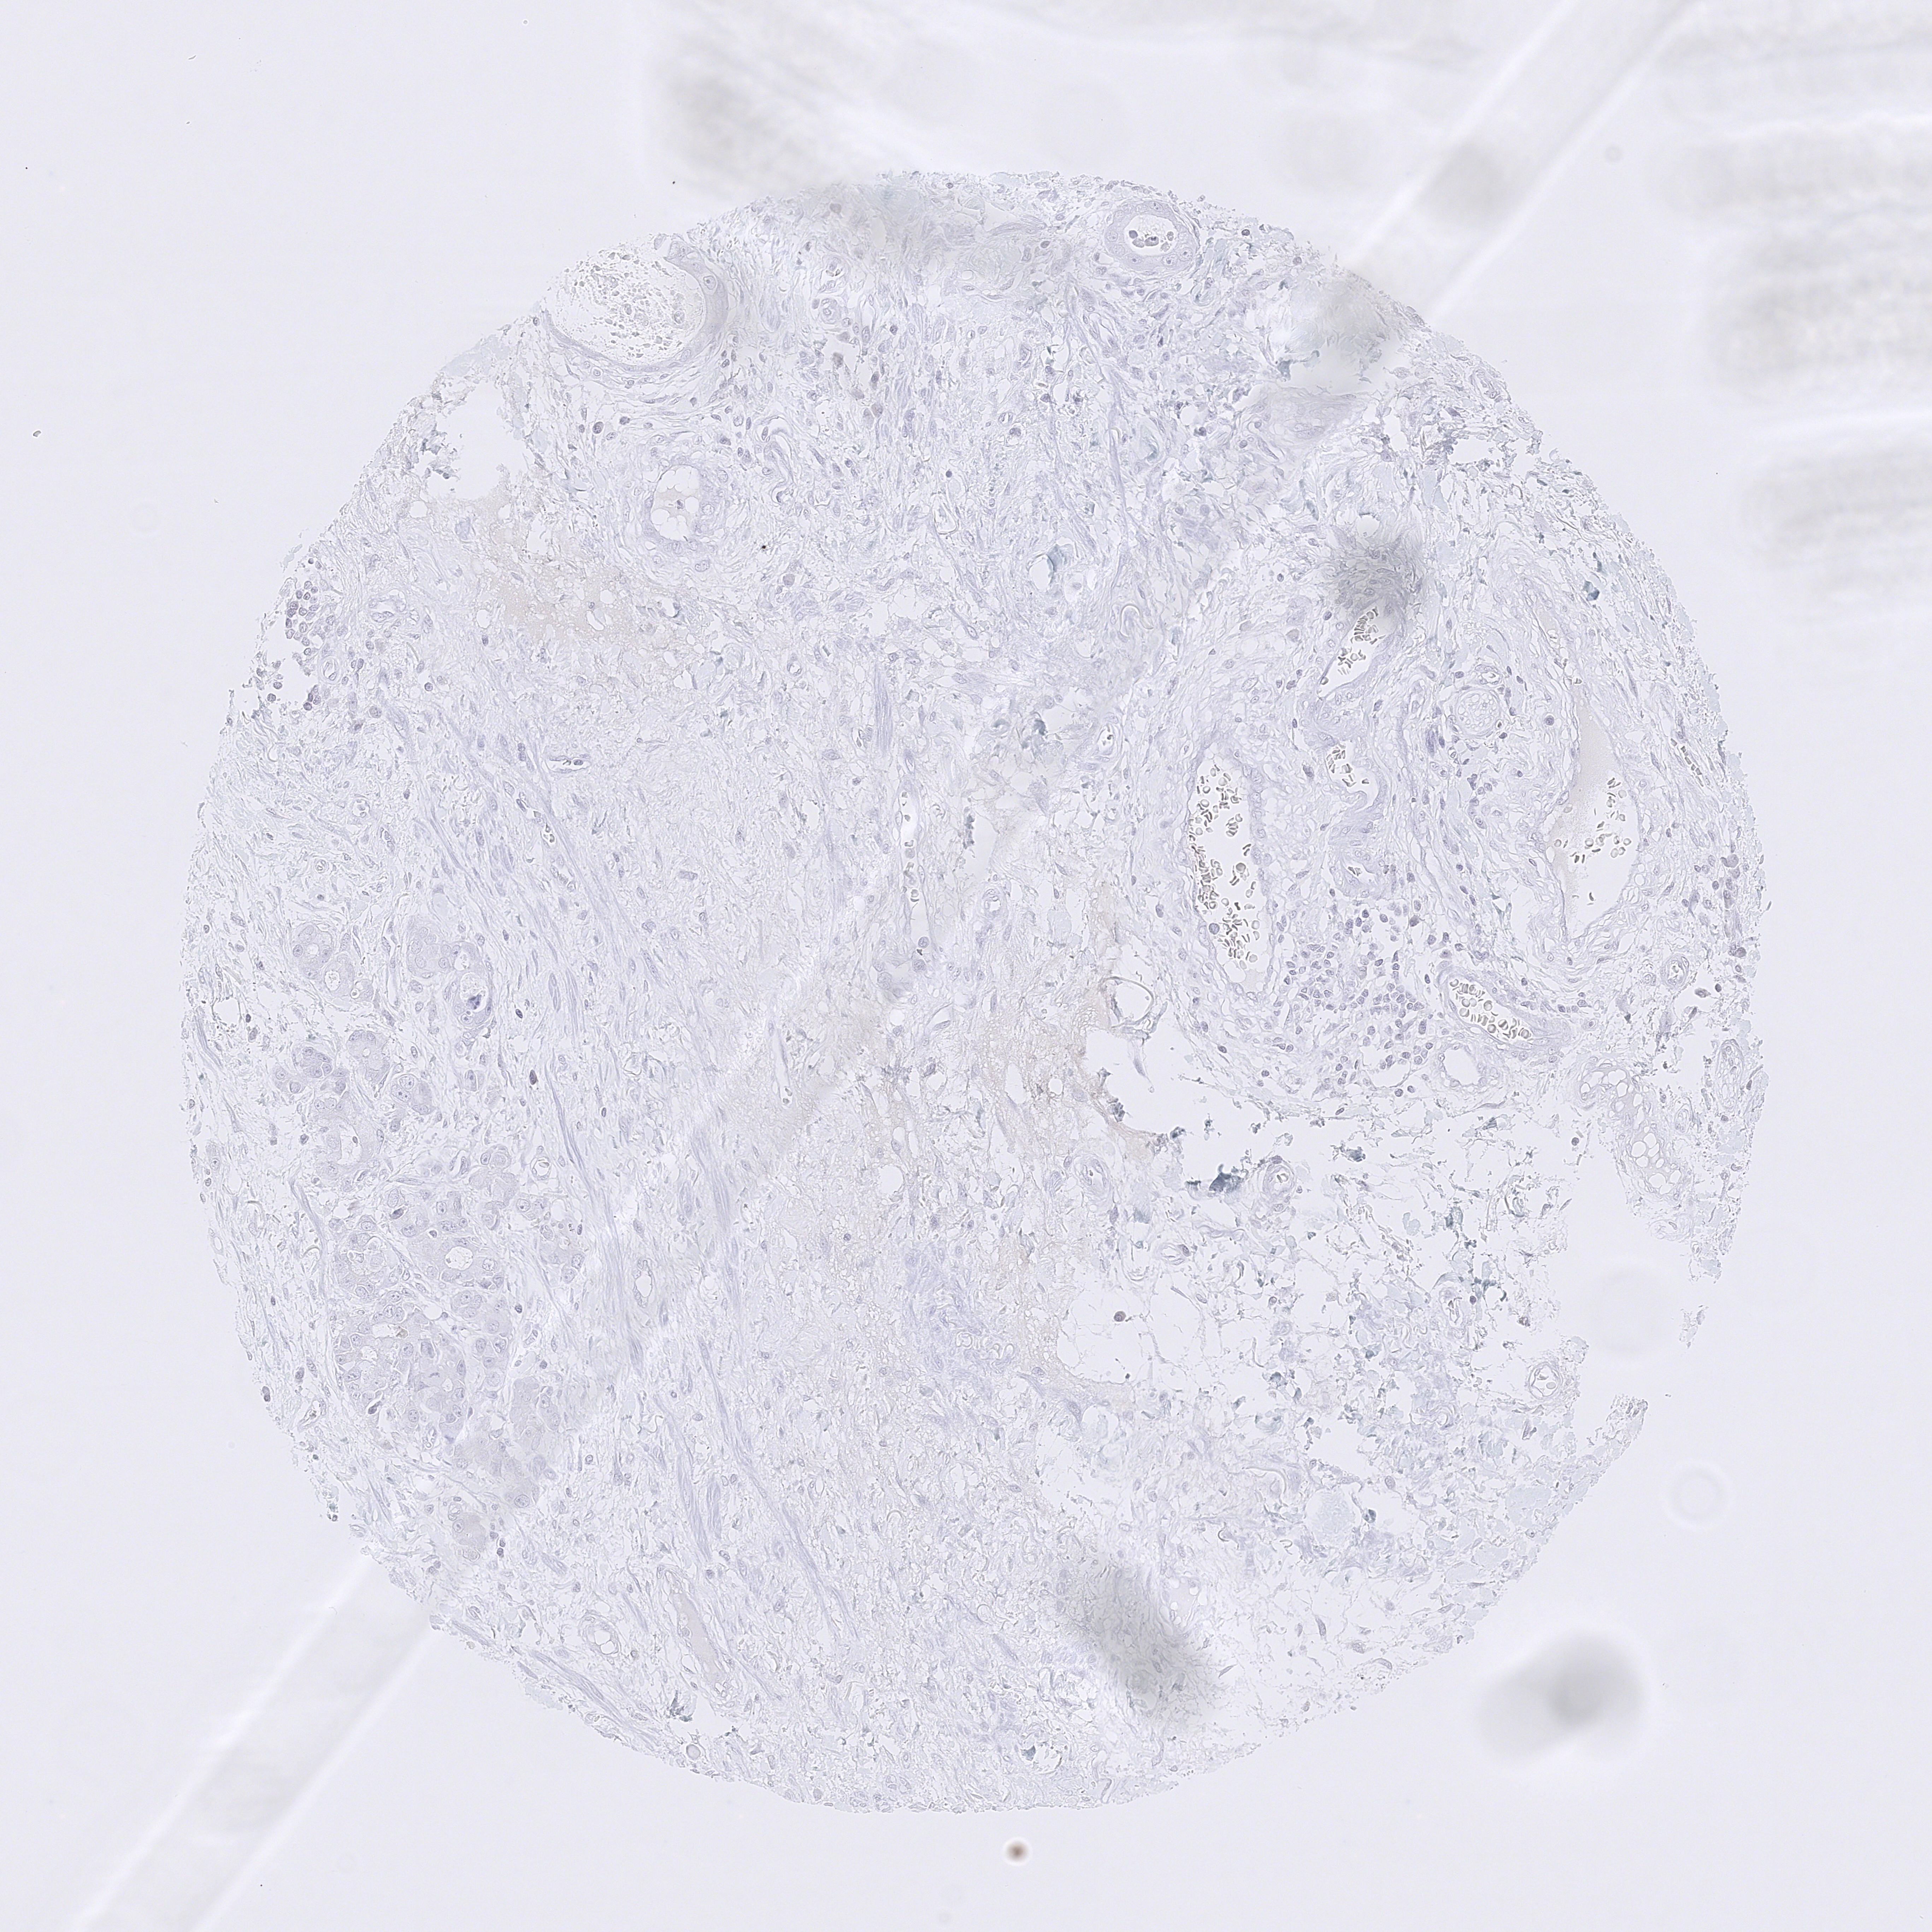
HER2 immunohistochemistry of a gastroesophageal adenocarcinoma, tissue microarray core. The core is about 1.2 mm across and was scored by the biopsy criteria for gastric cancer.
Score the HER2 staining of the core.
Negative for HER2 by immunohistochemistry (score 1+).